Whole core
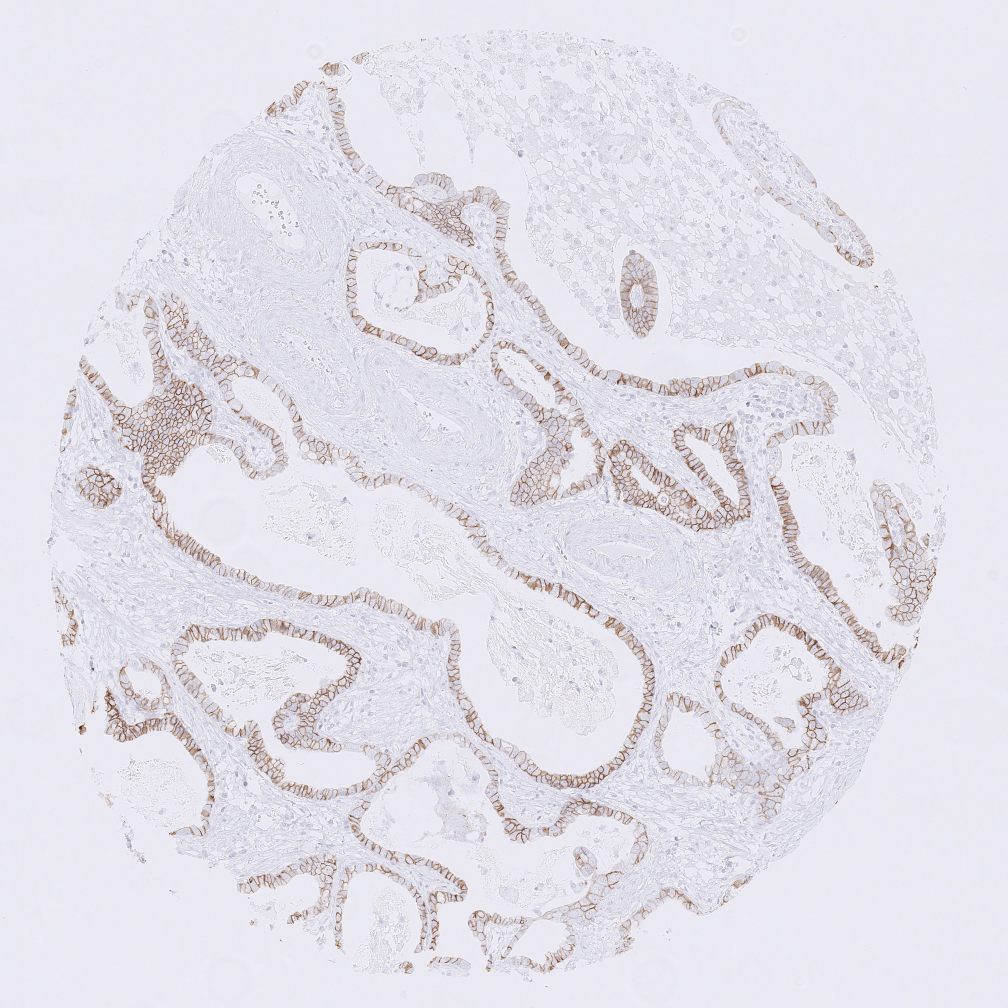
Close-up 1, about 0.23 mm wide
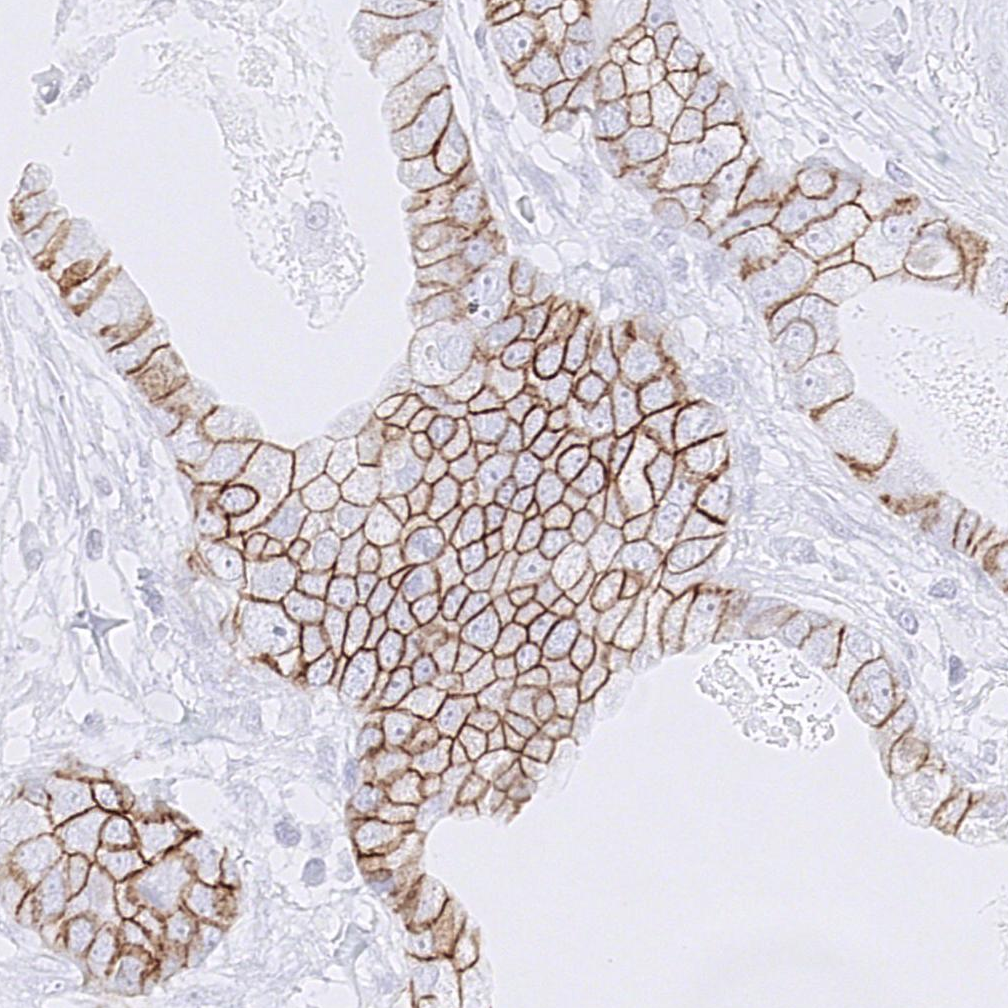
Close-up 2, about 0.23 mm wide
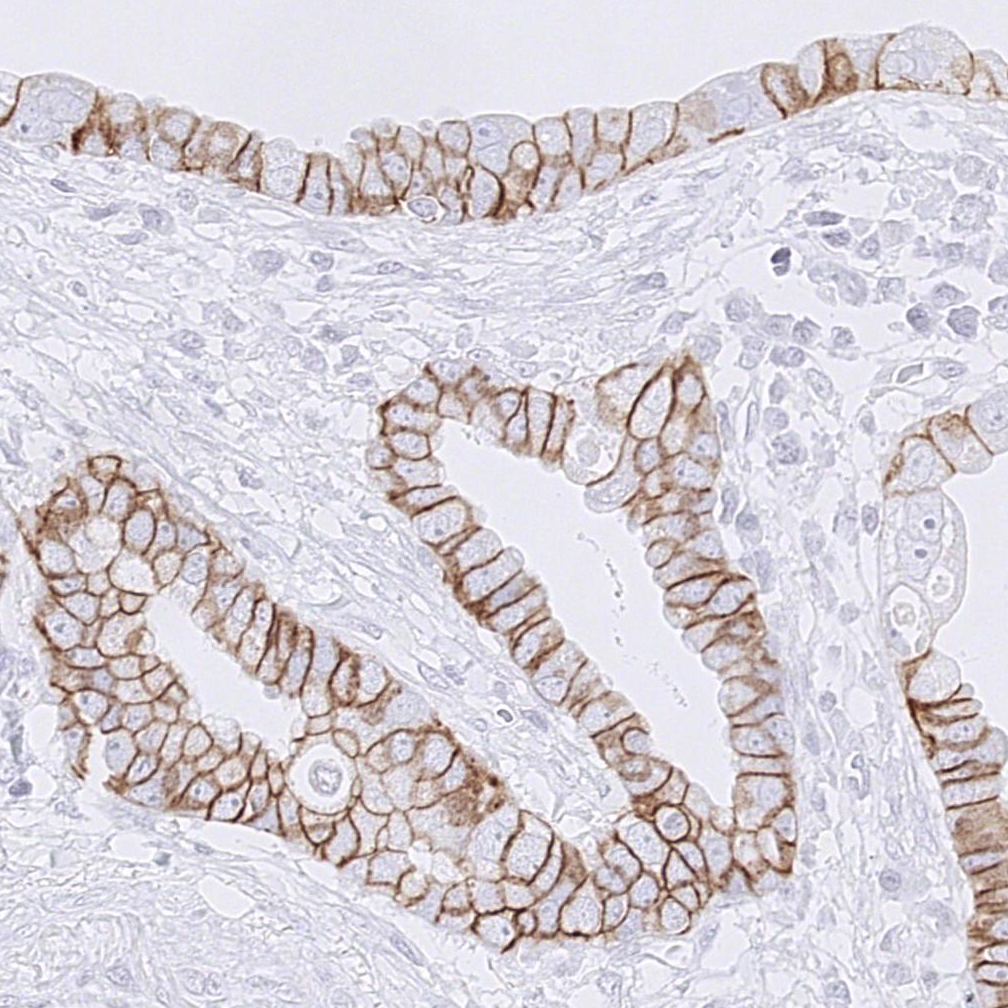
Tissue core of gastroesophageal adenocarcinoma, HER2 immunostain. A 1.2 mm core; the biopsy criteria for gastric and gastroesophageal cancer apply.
HER2 IHC score: 2+
Interpretation: equivocal. In situ hybridization is needed.
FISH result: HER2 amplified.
The final HER2 status is positive.